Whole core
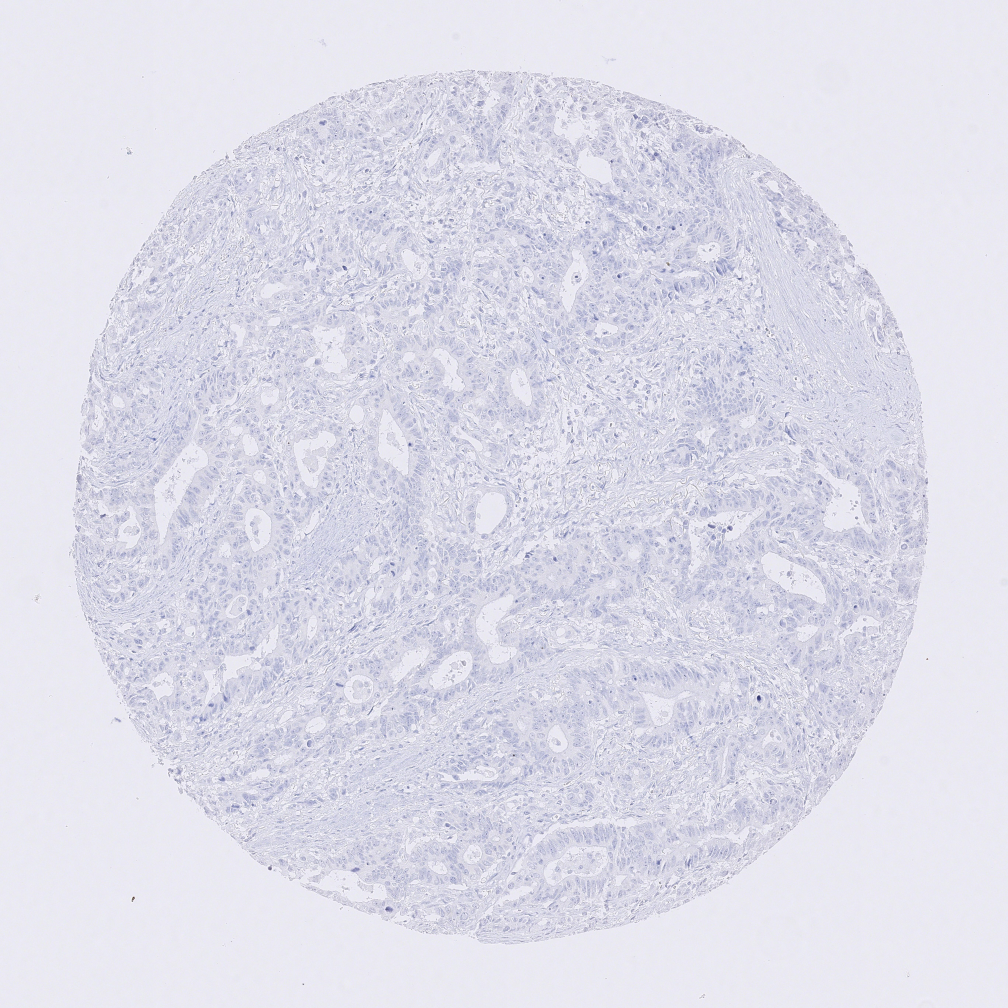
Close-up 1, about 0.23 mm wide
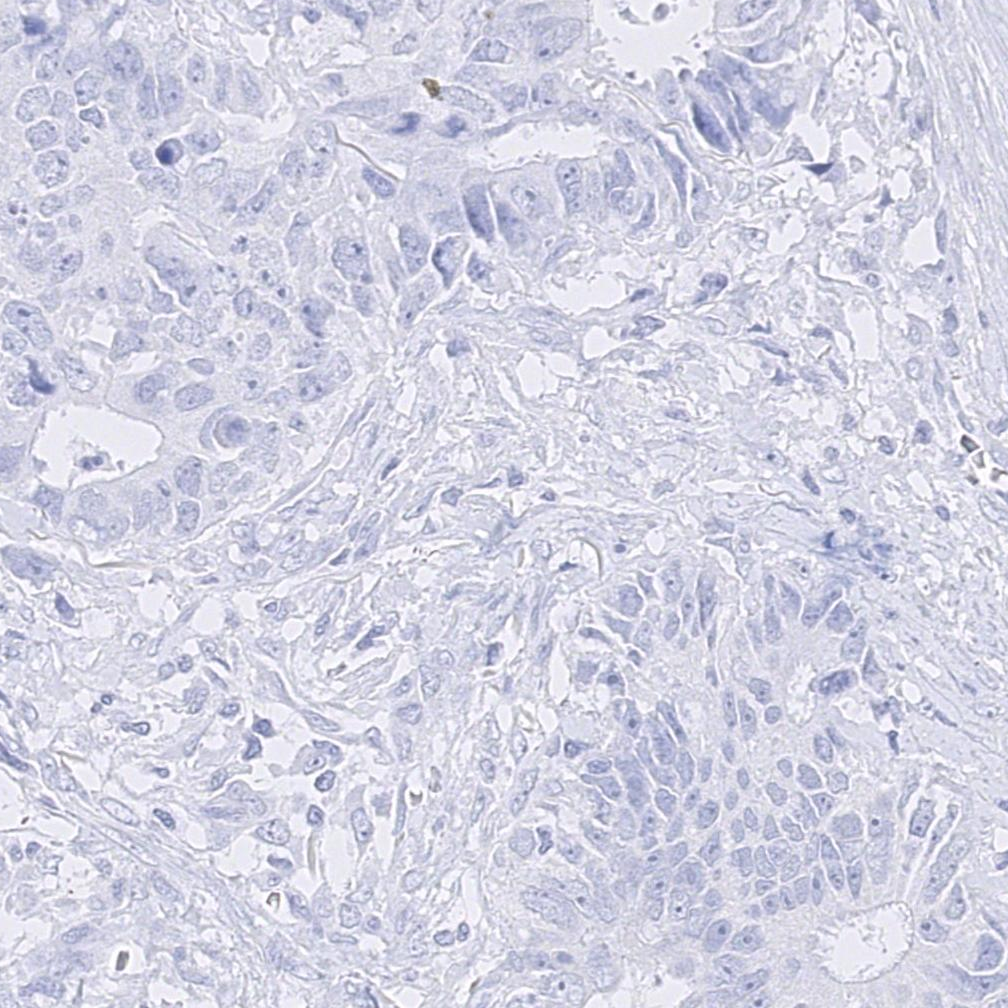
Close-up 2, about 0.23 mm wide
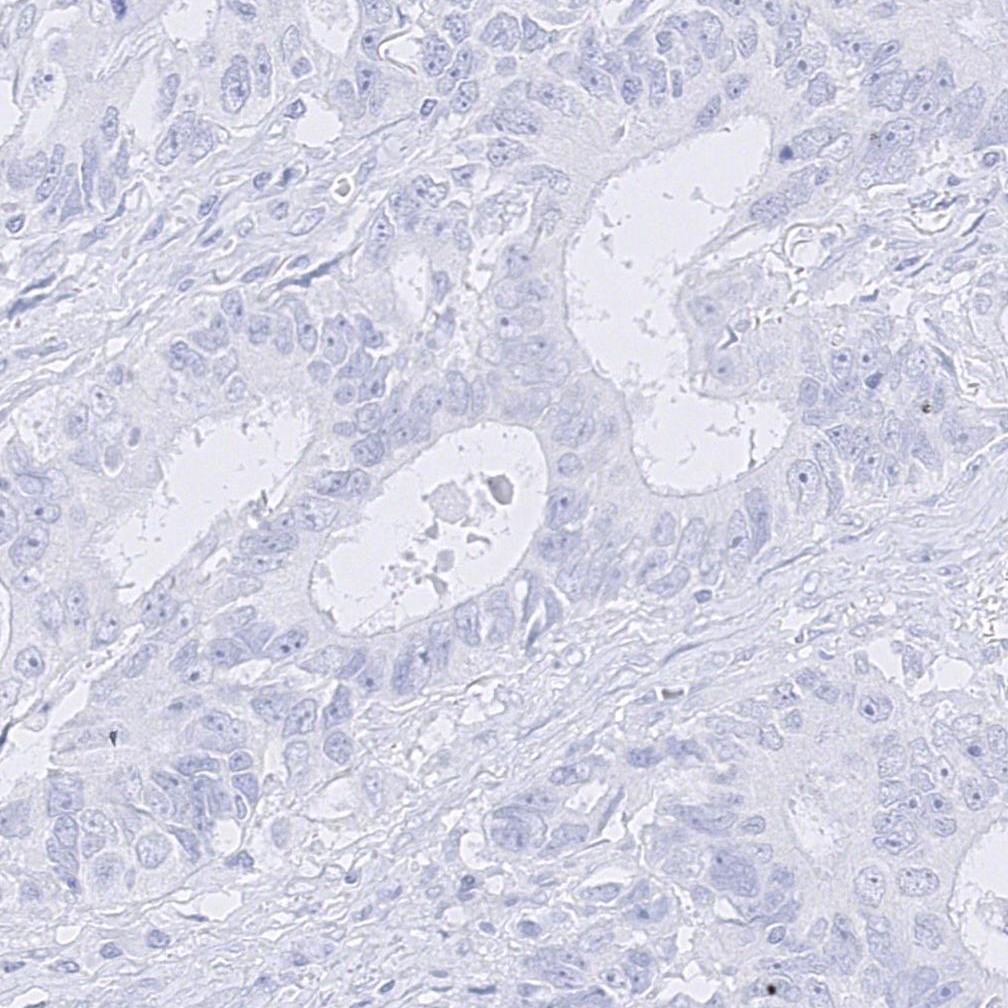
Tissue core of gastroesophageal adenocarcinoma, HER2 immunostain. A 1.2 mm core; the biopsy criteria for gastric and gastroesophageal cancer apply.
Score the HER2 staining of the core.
HER2 score 0, defined as no group of 5 or more tumor cells with membrane staining. The result is negative.